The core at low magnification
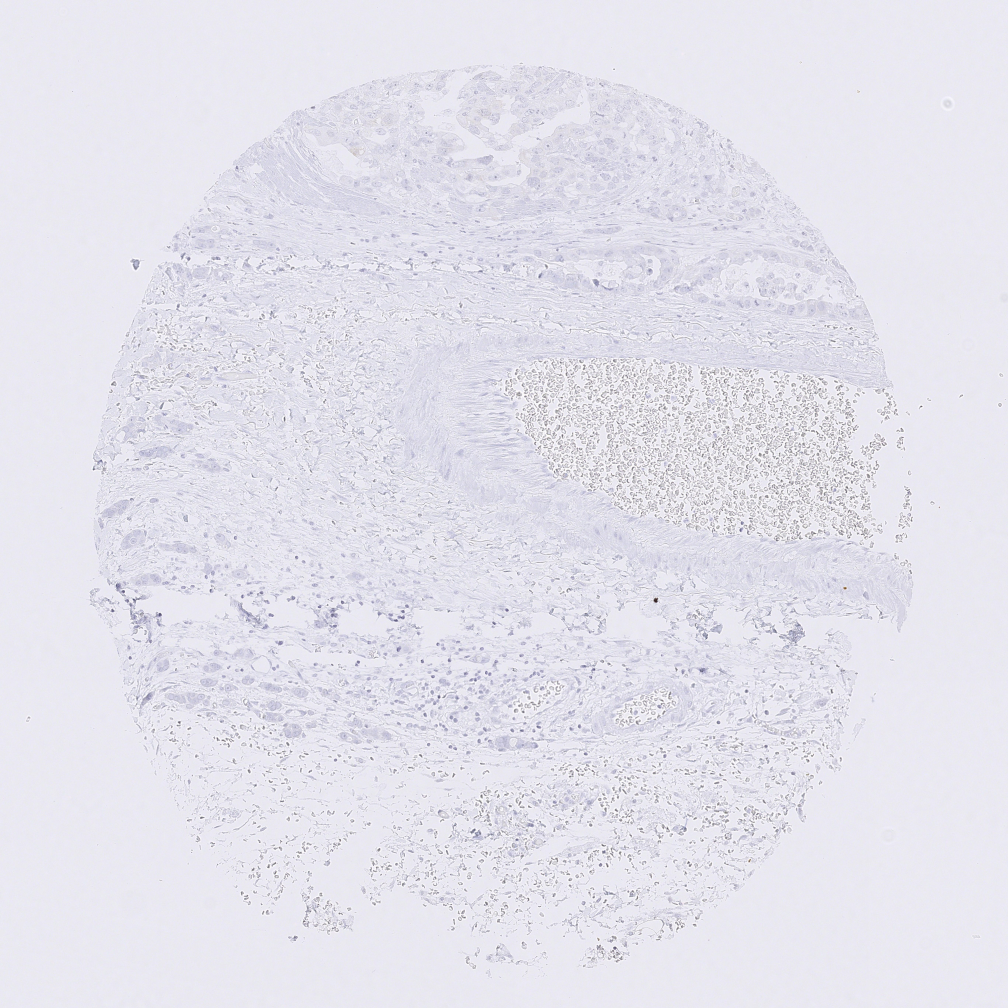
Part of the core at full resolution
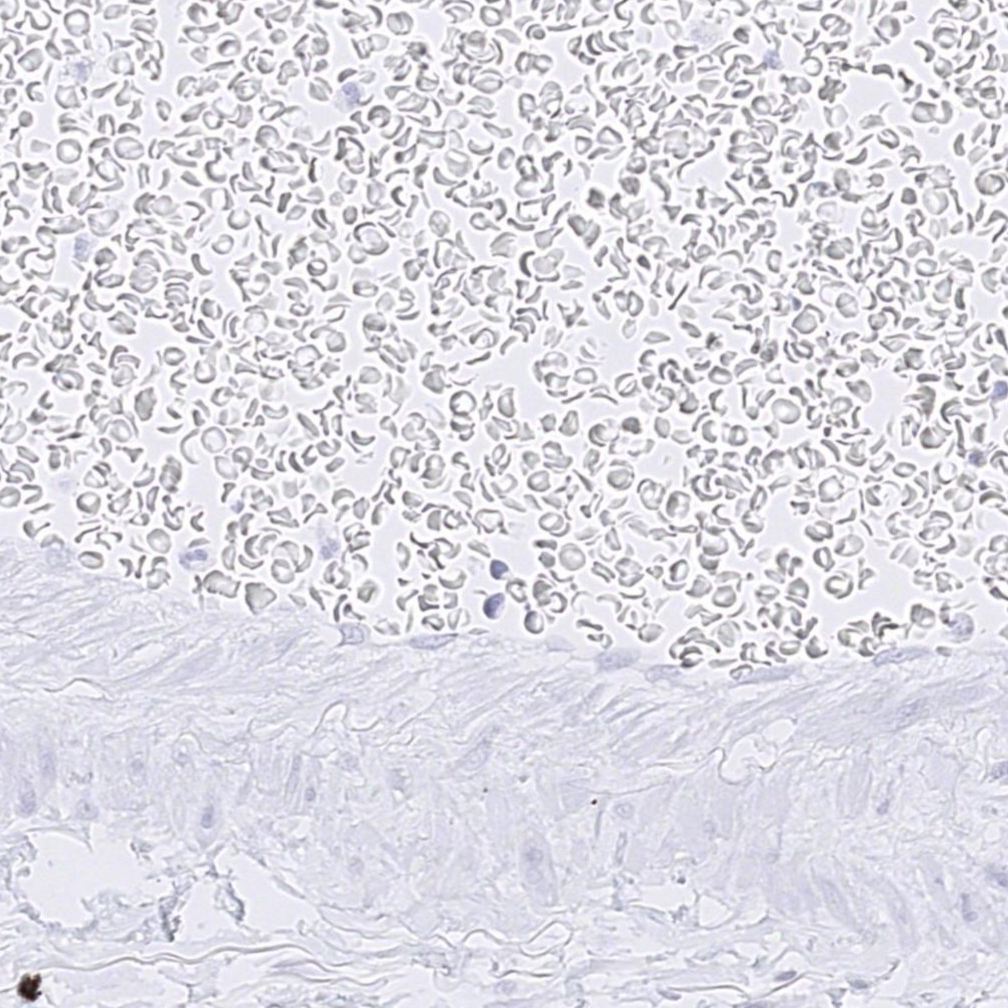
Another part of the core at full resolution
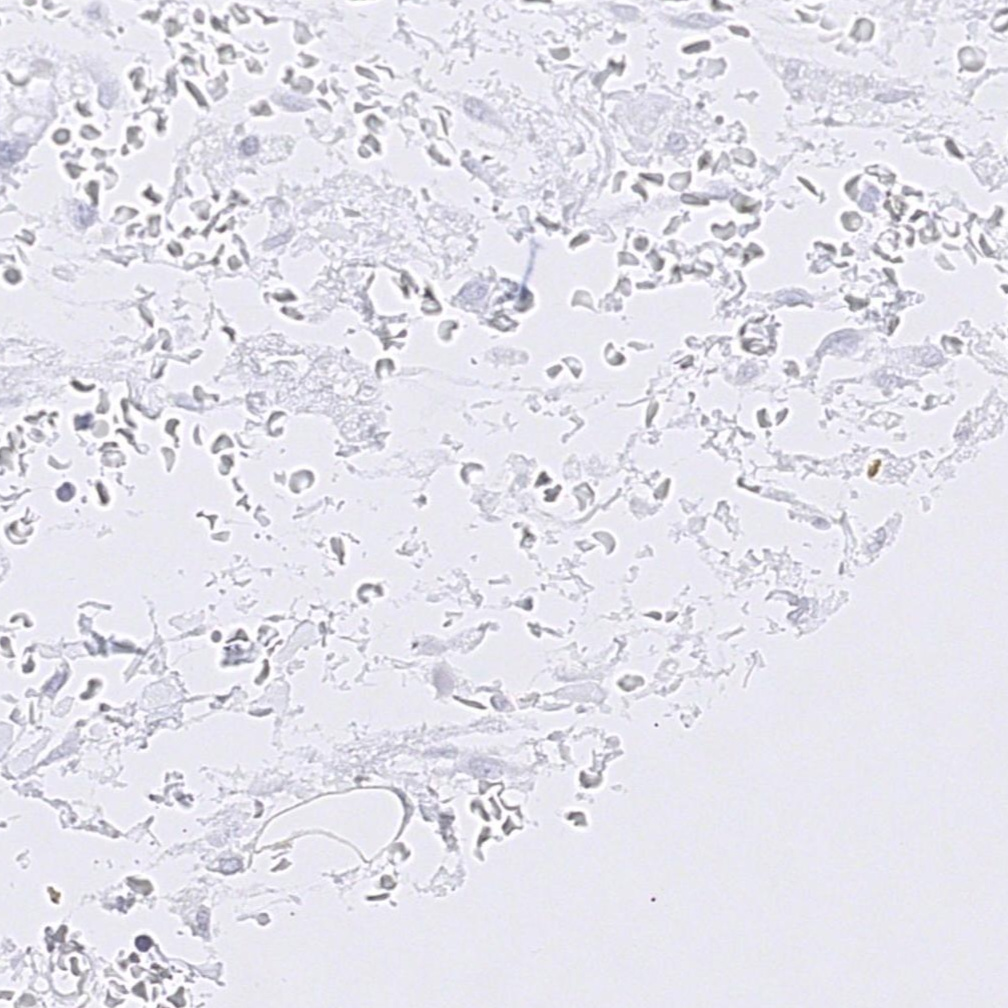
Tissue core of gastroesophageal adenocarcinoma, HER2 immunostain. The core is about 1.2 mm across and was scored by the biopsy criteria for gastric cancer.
HER2 score: 0 (negative).